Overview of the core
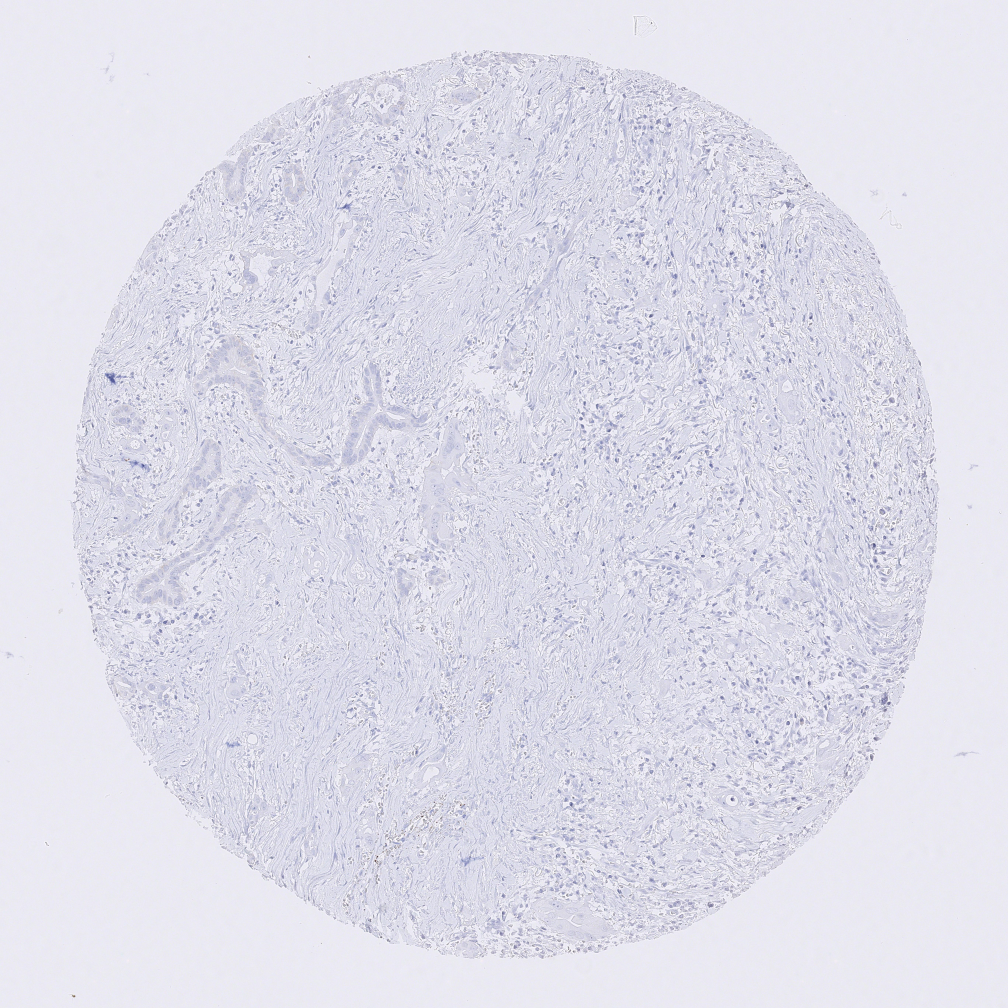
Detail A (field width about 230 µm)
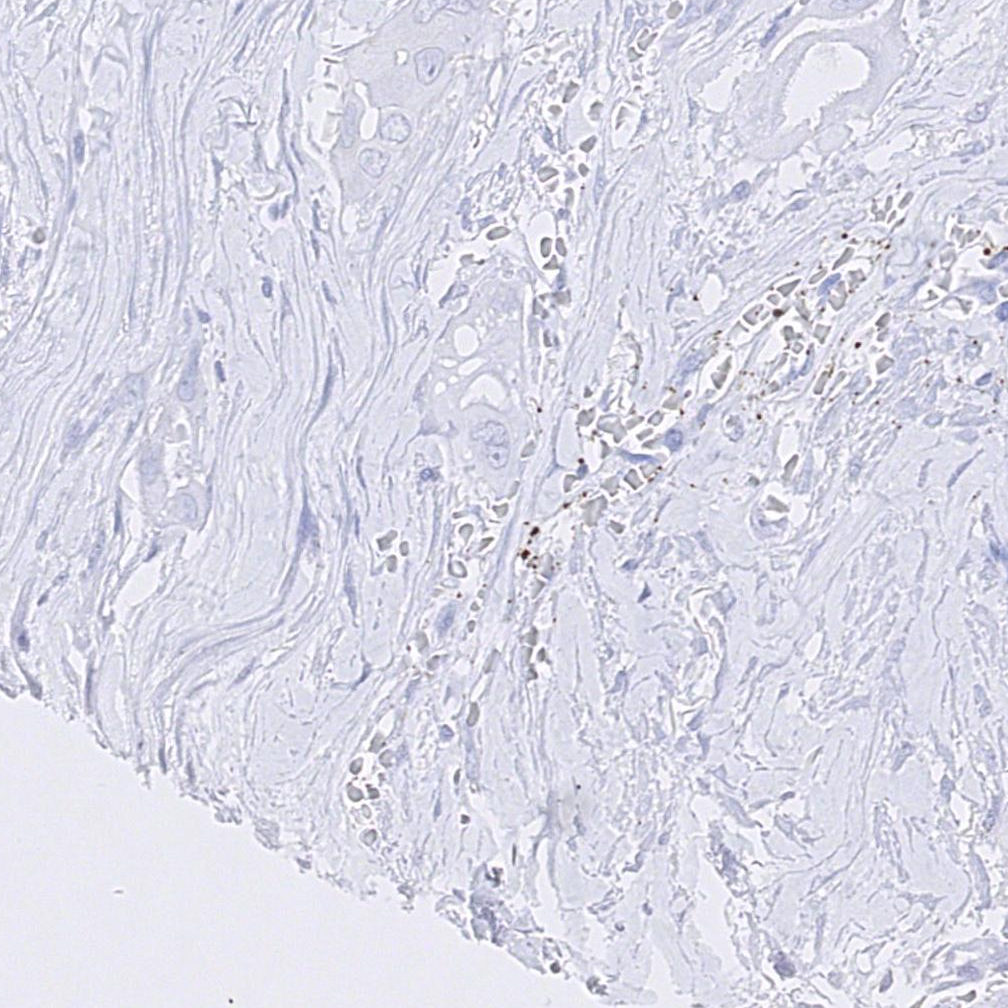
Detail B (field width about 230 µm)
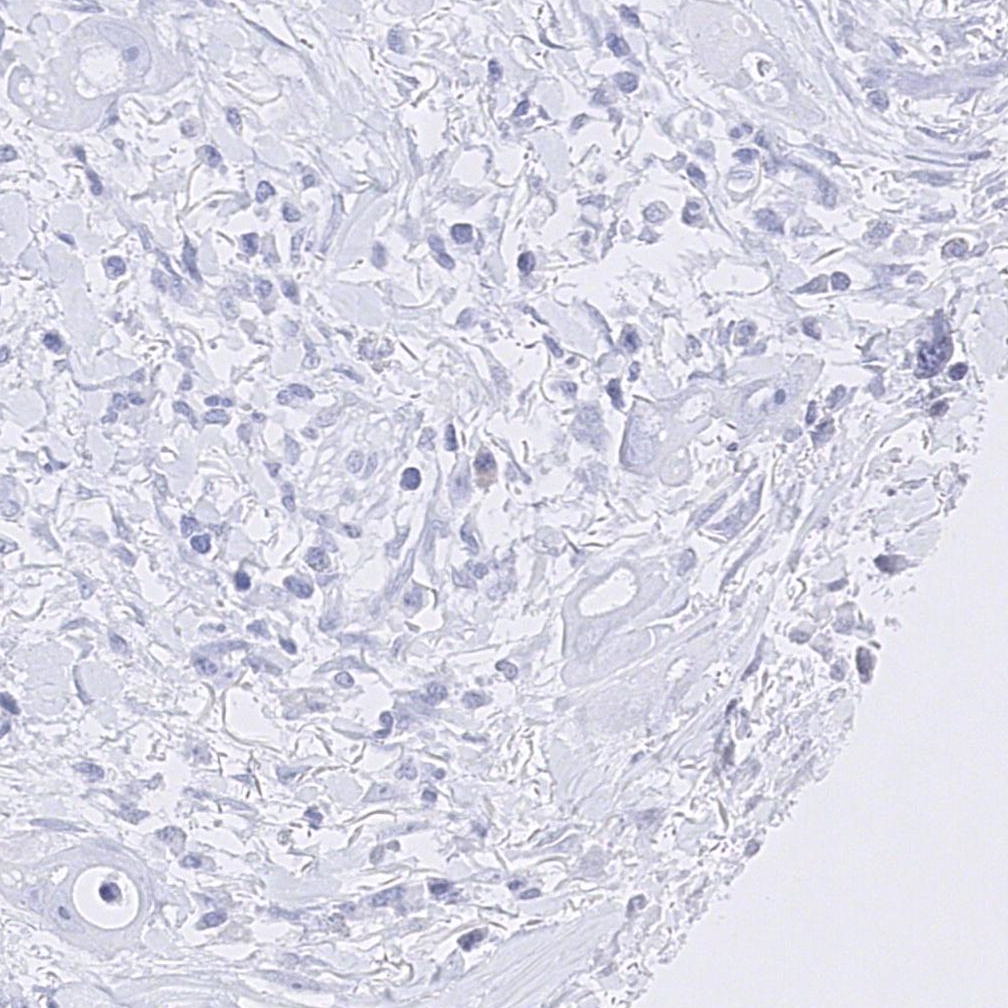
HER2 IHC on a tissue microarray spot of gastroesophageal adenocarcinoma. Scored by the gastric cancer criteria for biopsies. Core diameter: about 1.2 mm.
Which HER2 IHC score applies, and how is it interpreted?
Negative for HER2 by immunohistochemistry (score 0).